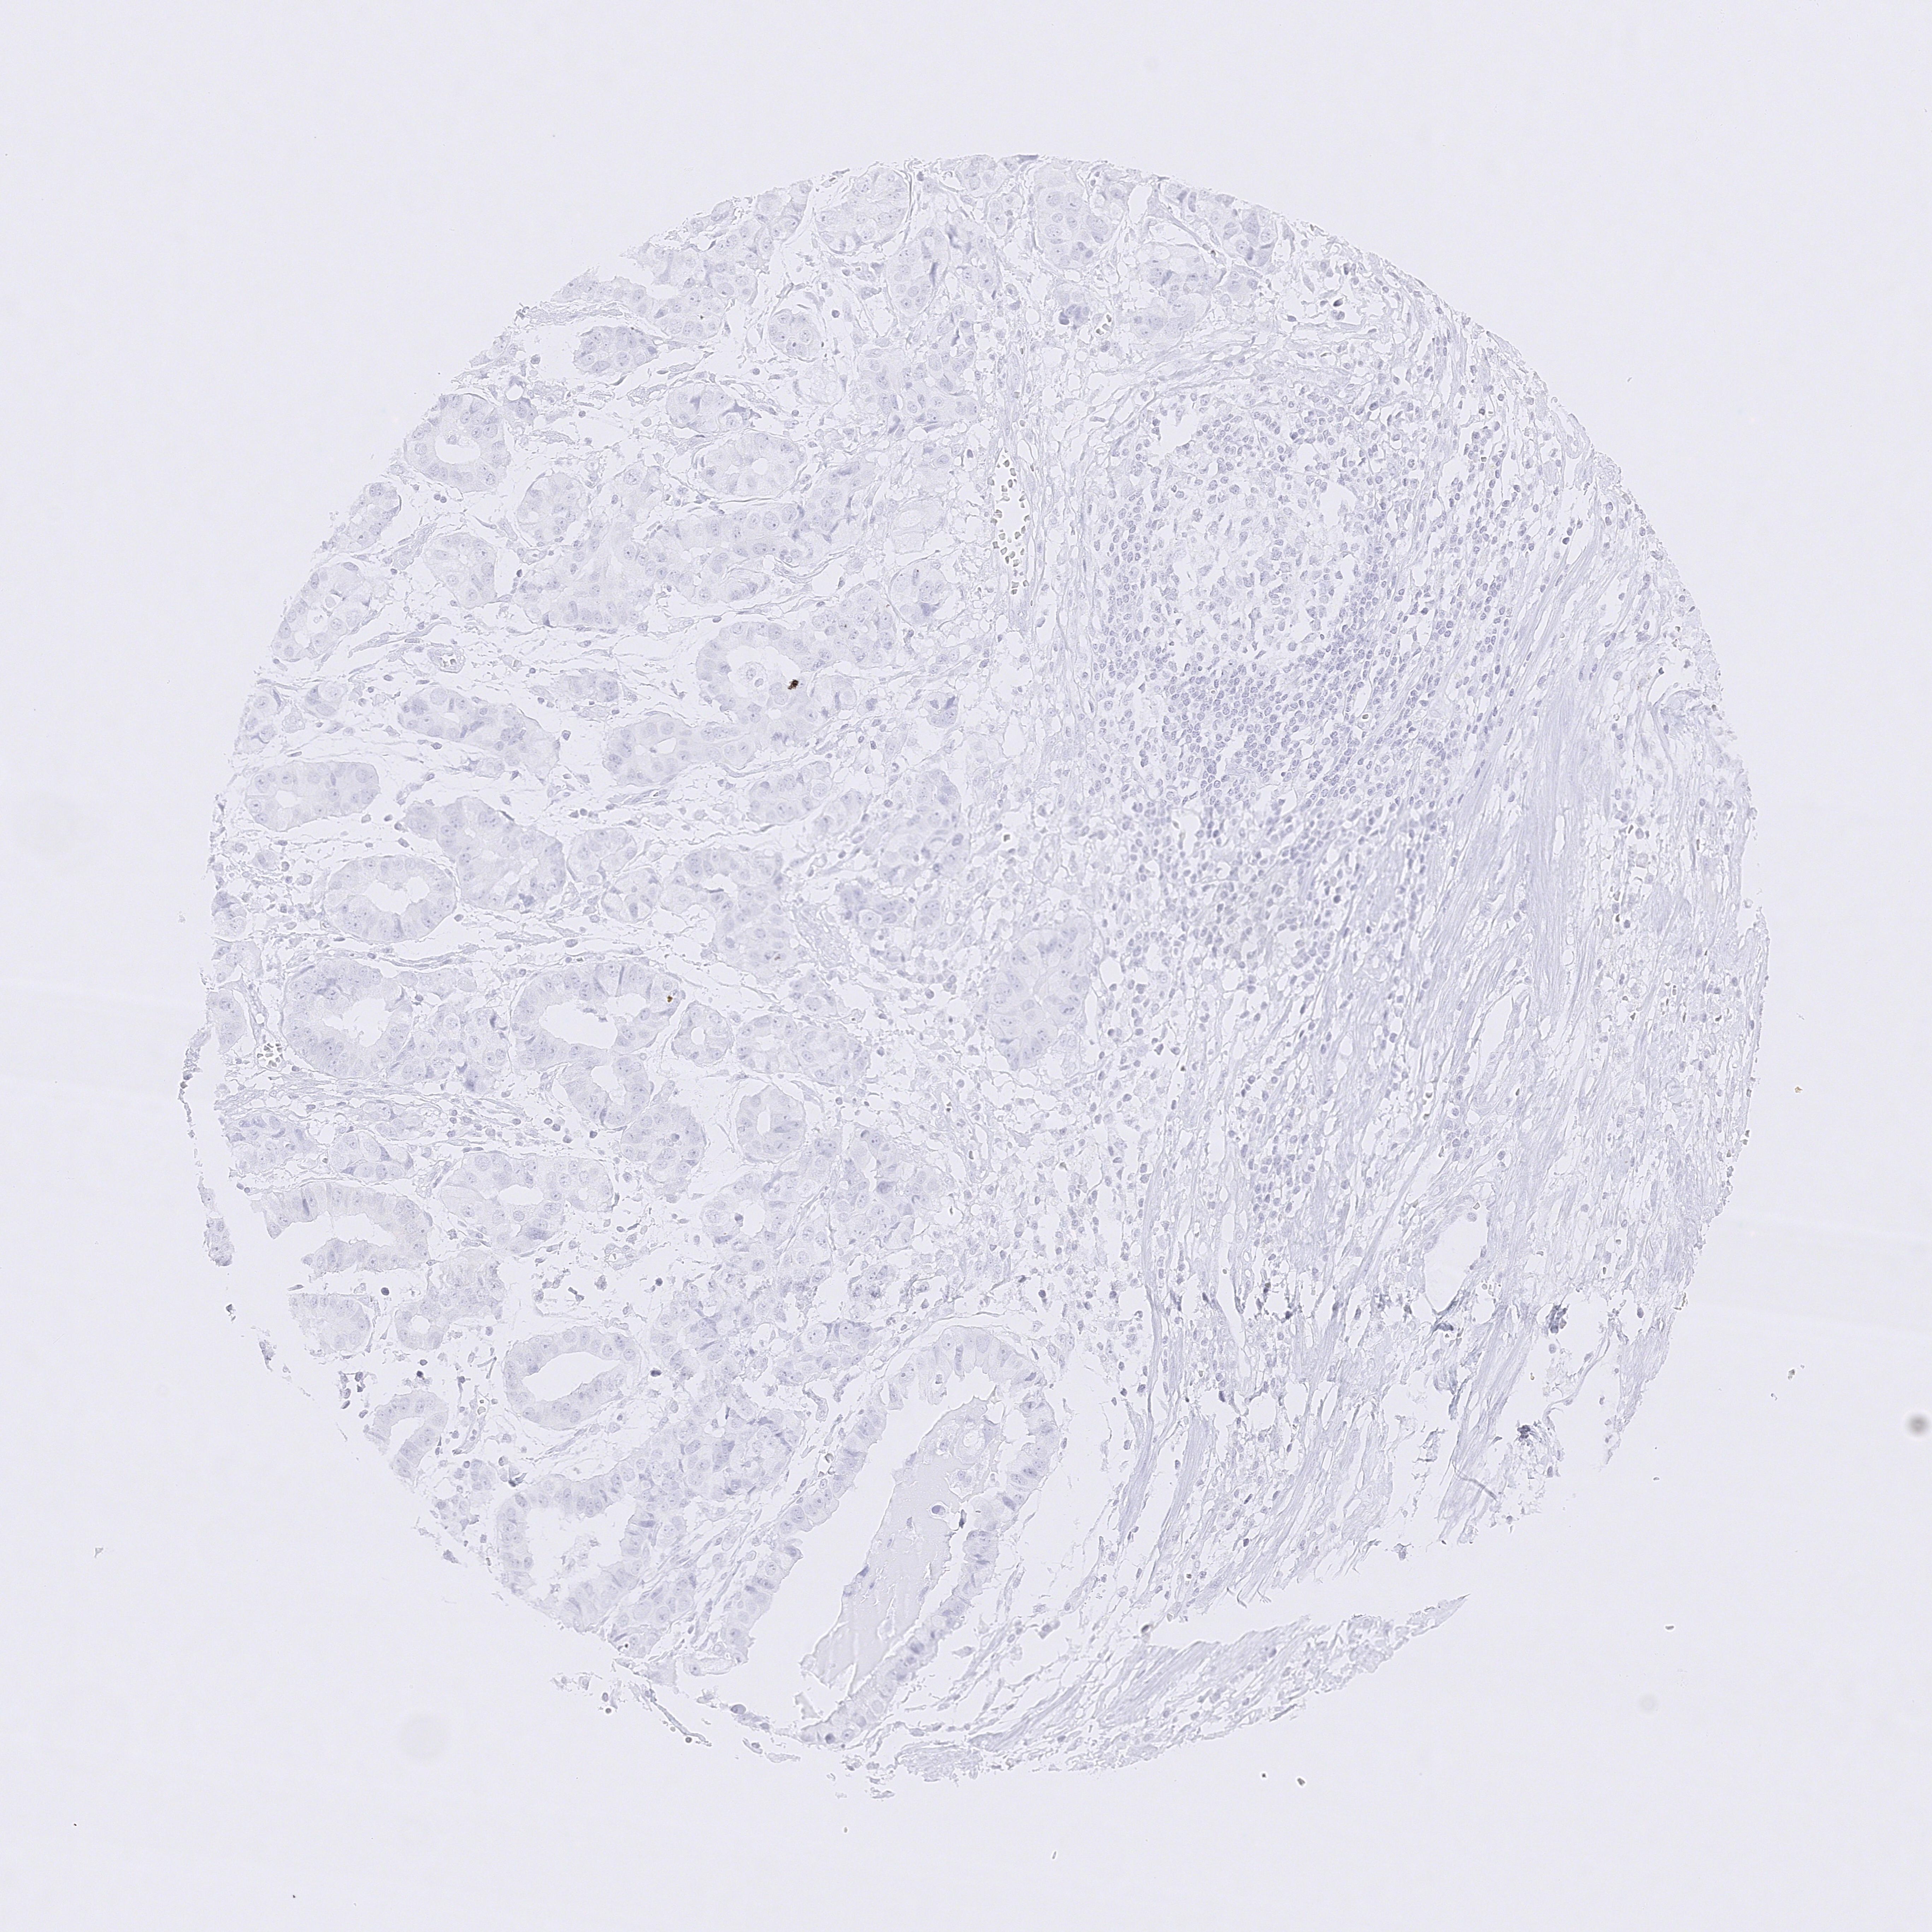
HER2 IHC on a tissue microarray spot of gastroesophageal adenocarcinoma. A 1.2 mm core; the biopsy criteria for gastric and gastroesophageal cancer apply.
IHC score 0, negative.